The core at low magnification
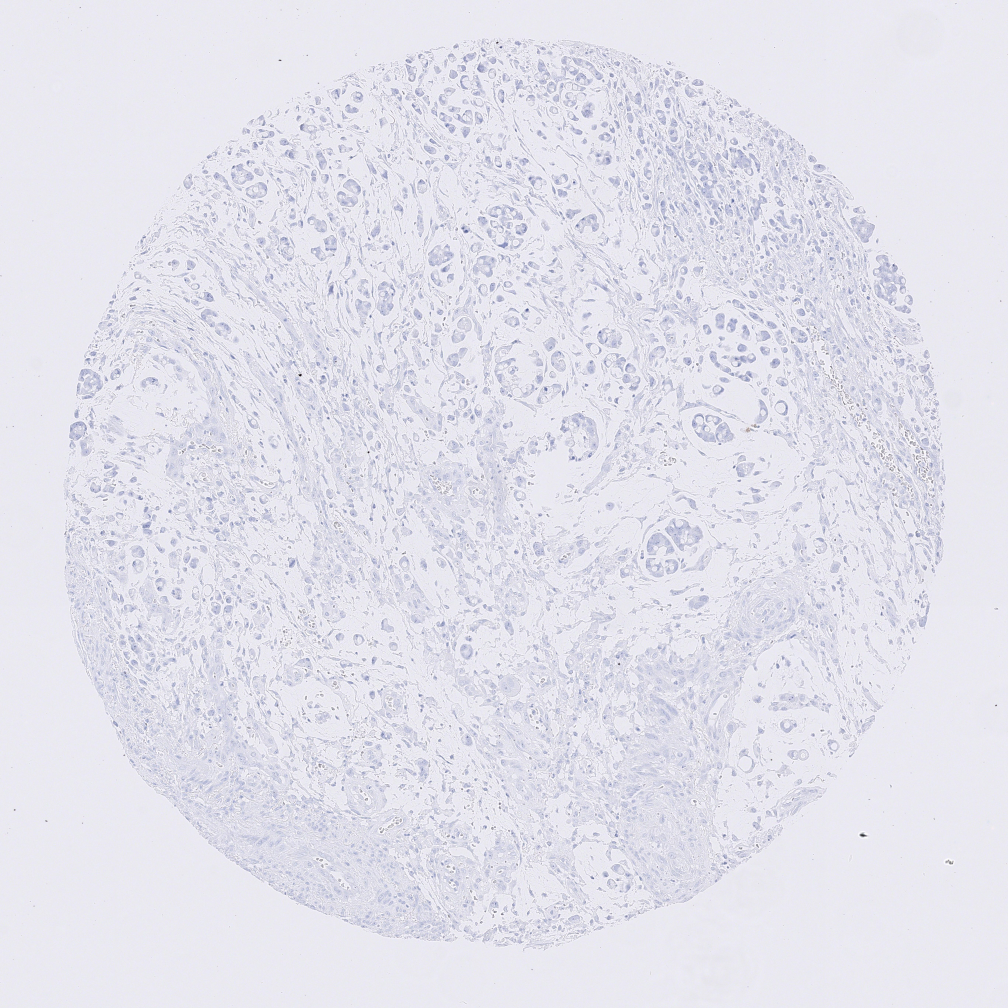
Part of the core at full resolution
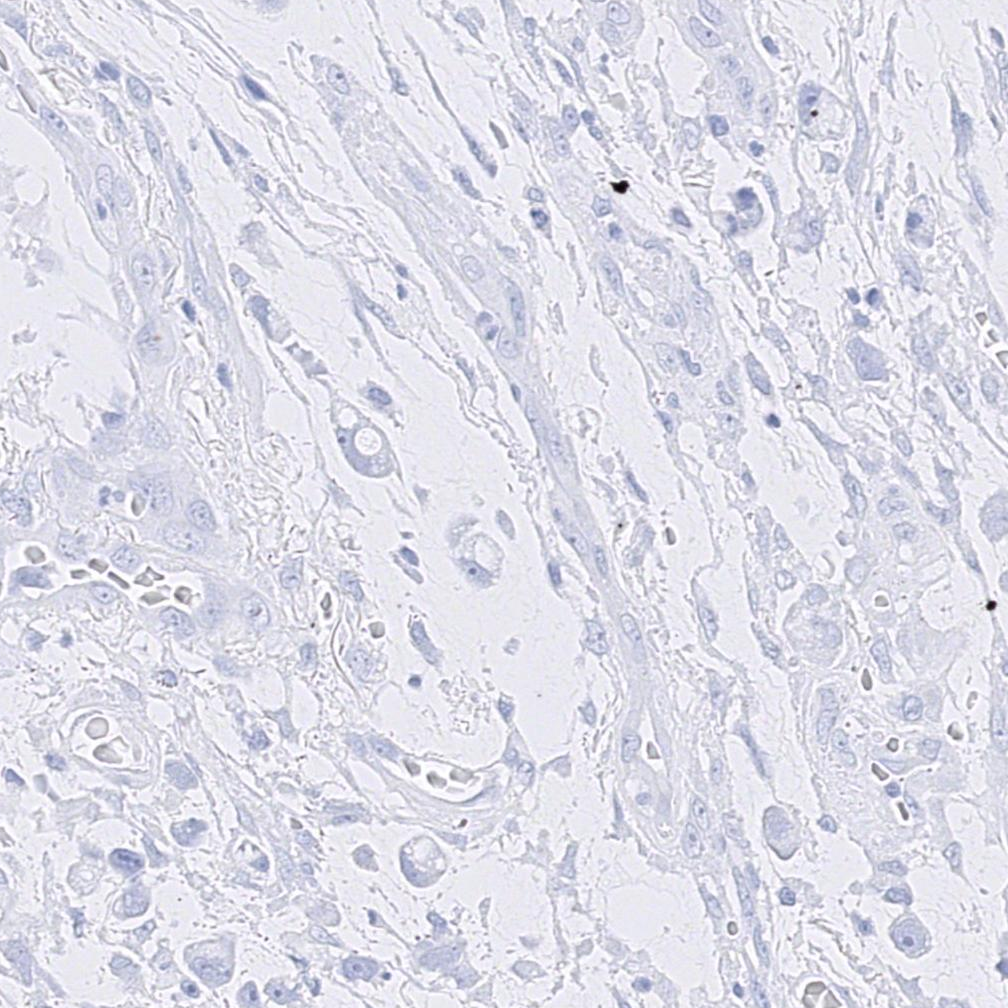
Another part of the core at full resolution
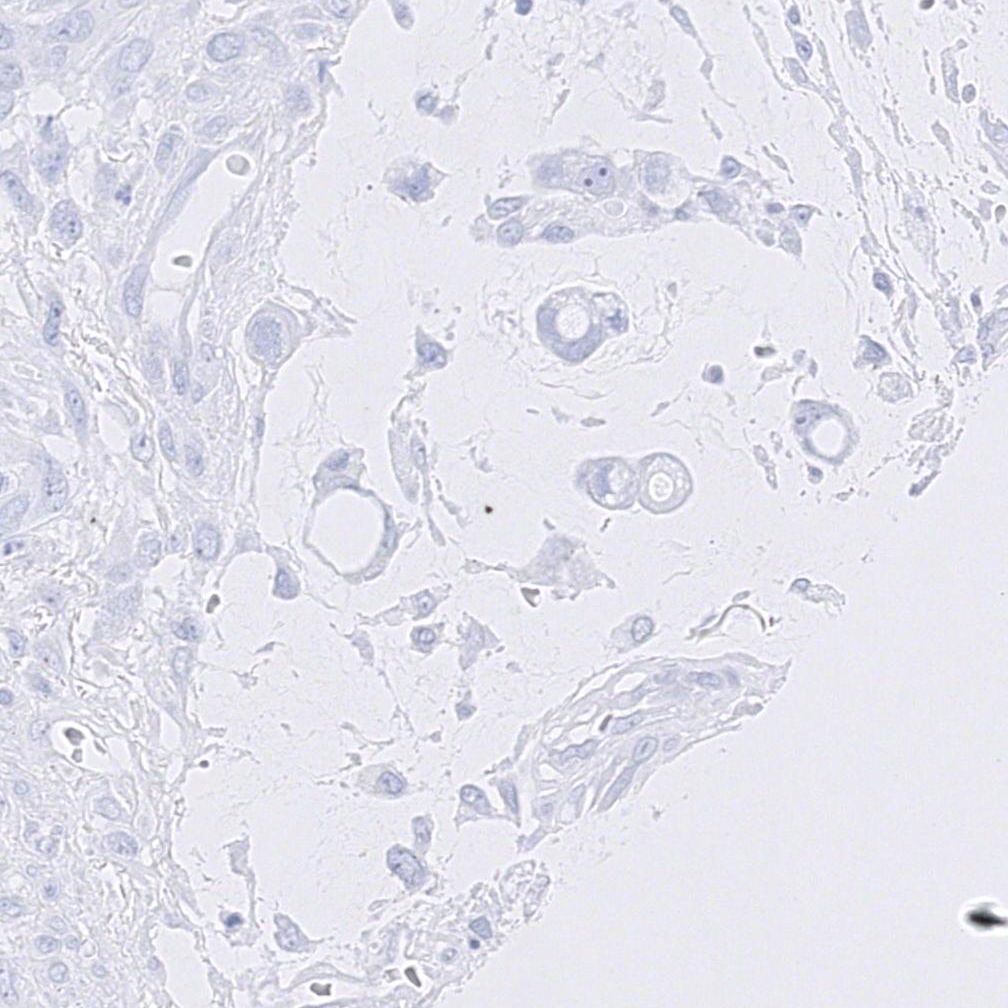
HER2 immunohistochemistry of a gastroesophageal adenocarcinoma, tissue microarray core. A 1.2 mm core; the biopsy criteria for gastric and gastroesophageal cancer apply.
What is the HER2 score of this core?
Score 0, which is negative.